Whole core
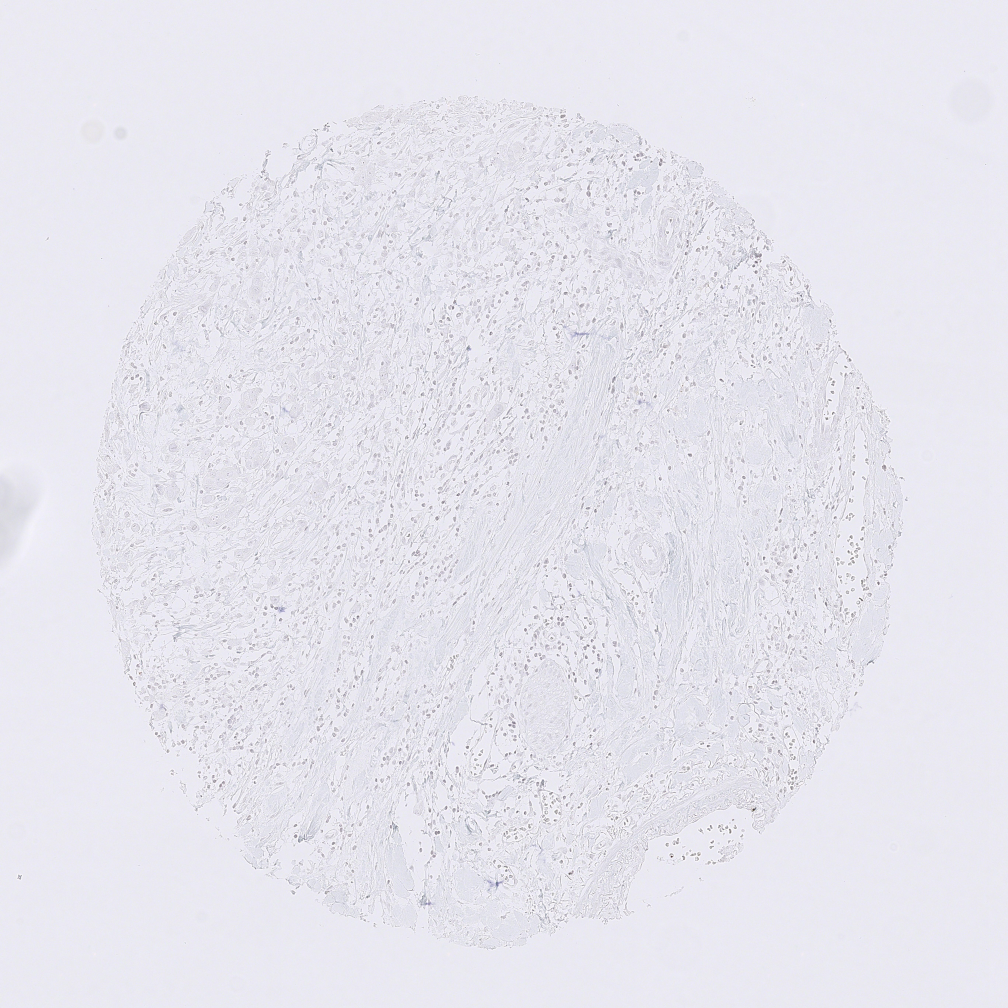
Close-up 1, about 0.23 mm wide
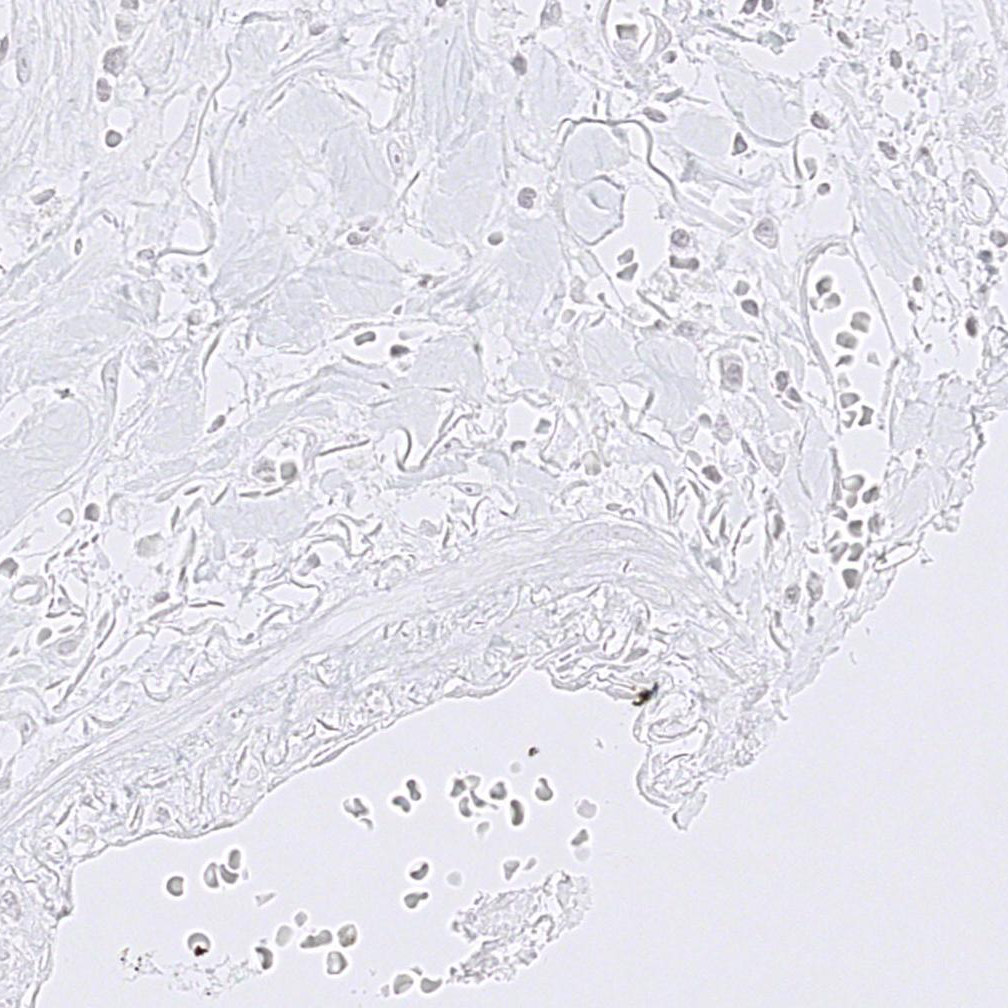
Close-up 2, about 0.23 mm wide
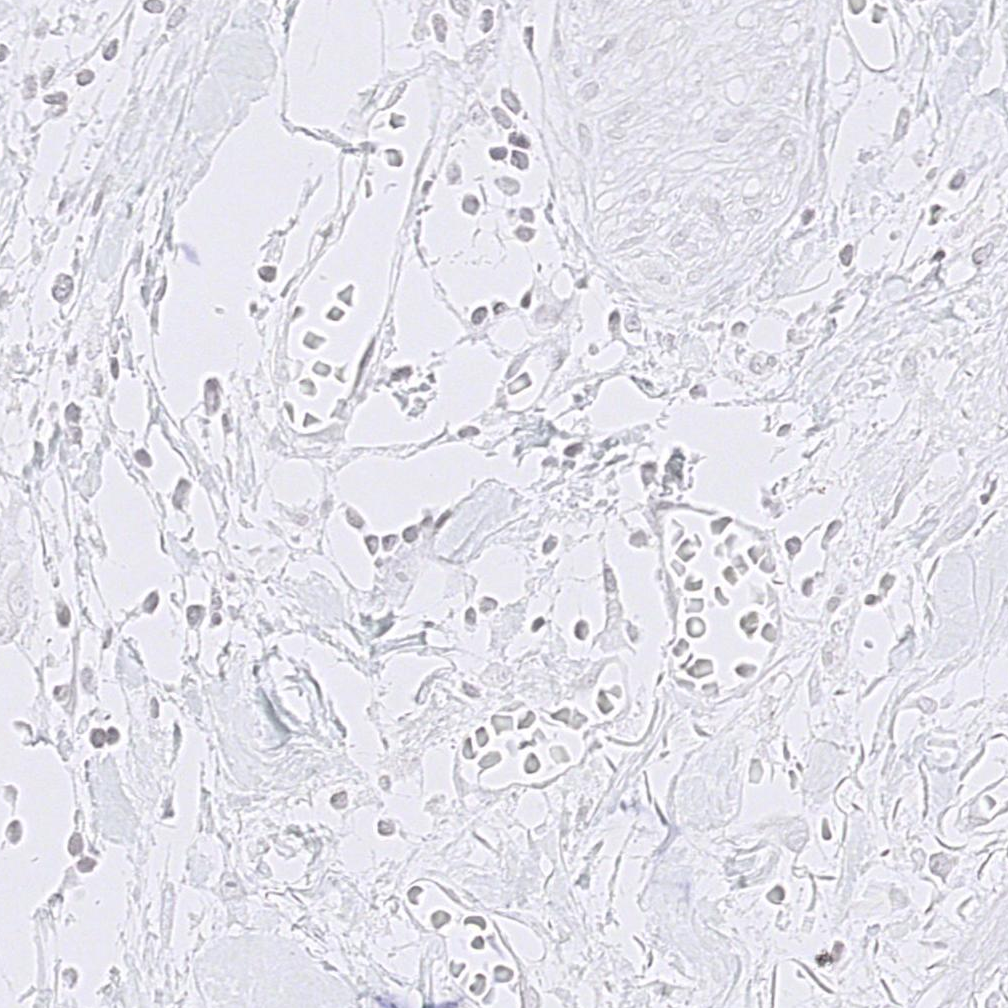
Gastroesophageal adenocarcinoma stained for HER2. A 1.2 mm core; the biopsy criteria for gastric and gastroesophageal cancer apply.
Score 0, which is negative.